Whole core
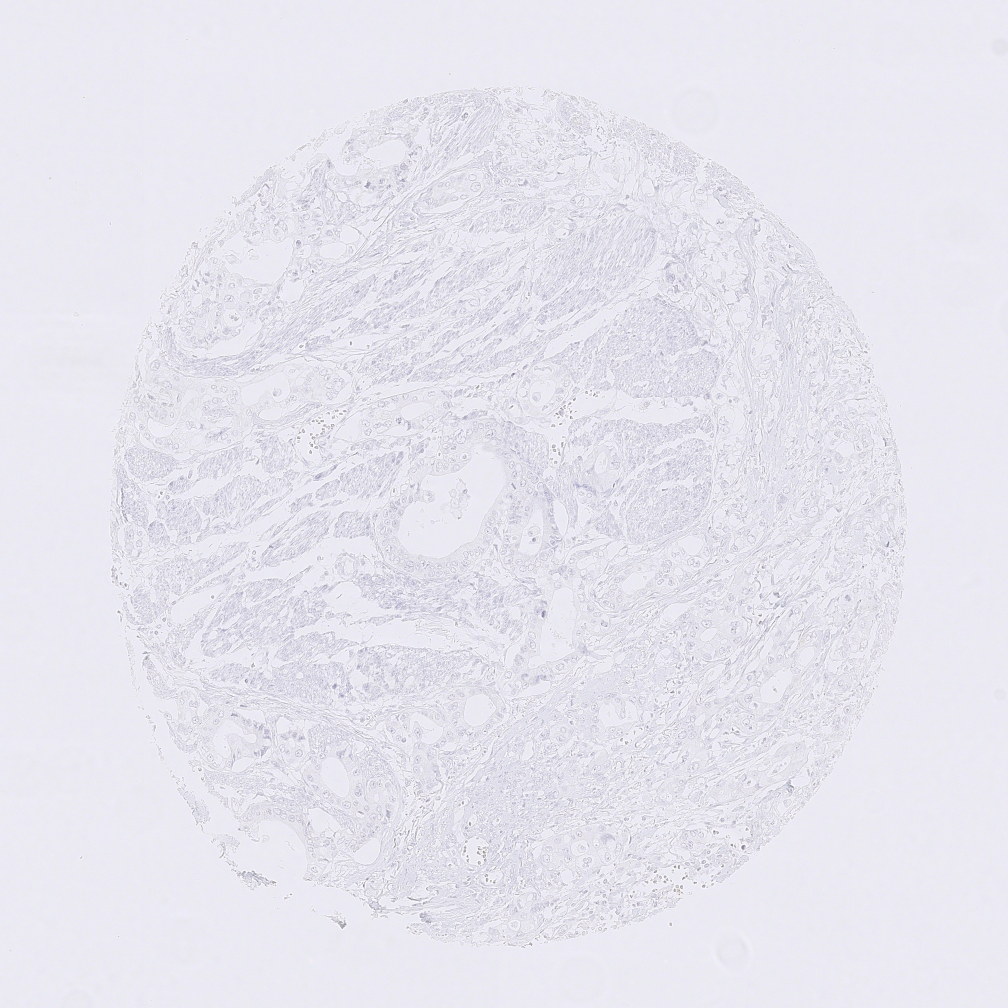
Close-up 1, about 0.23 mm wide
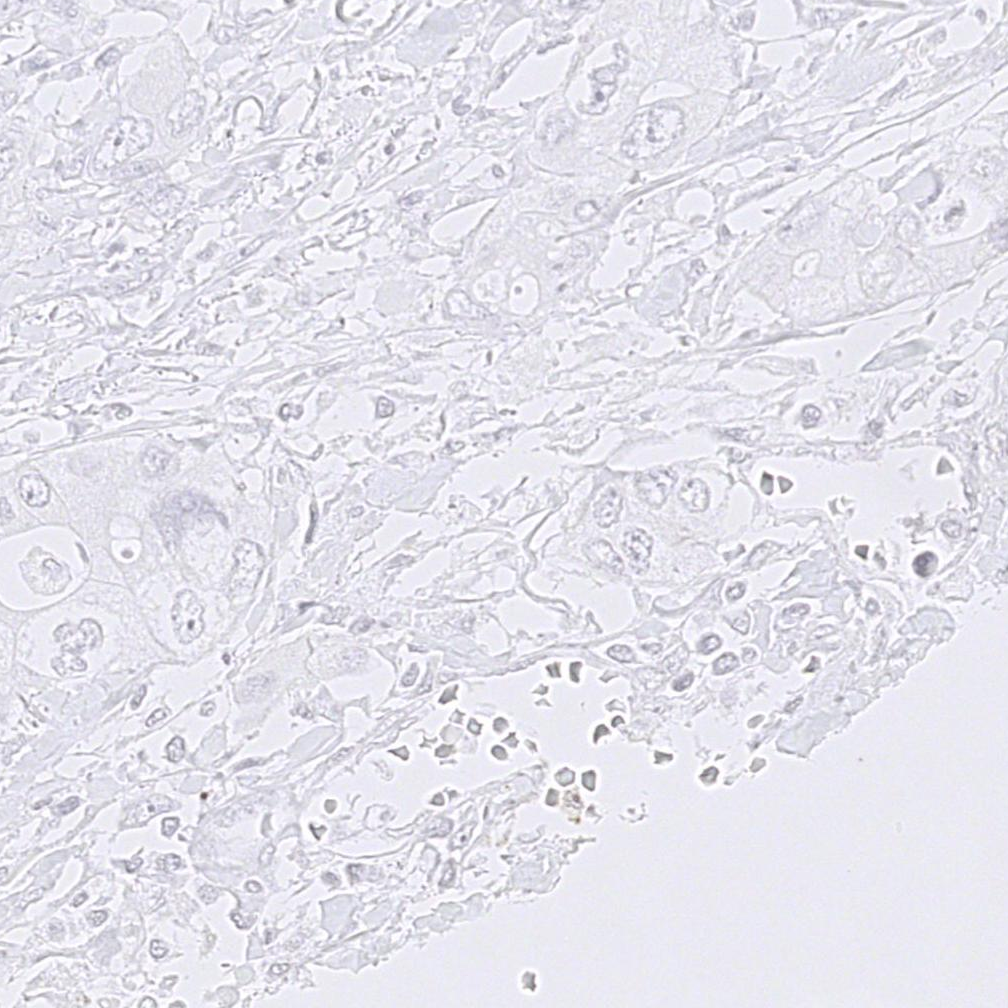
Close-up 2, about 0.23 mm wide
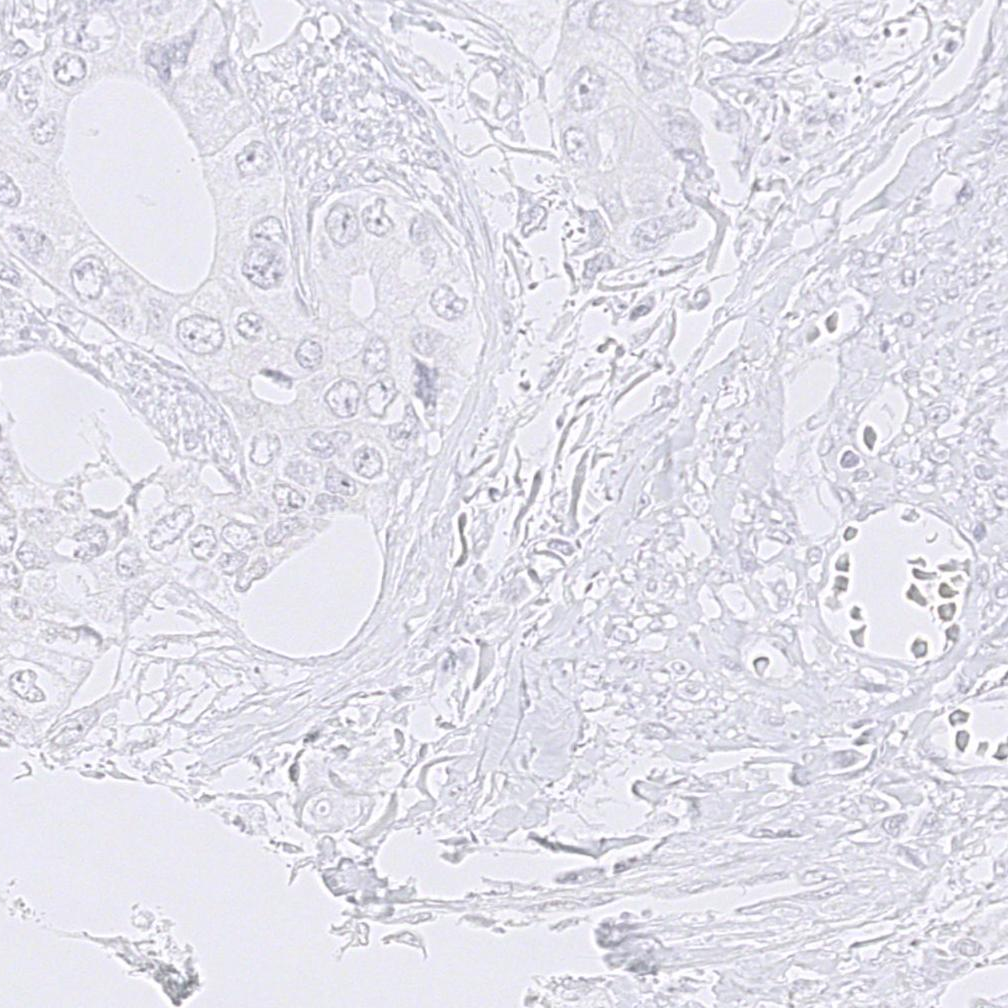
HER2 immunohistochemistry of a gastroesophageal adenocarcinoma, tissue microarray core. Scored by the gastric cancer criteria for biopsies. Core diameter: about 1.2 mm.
IHC score: 0
Interpretation: negative